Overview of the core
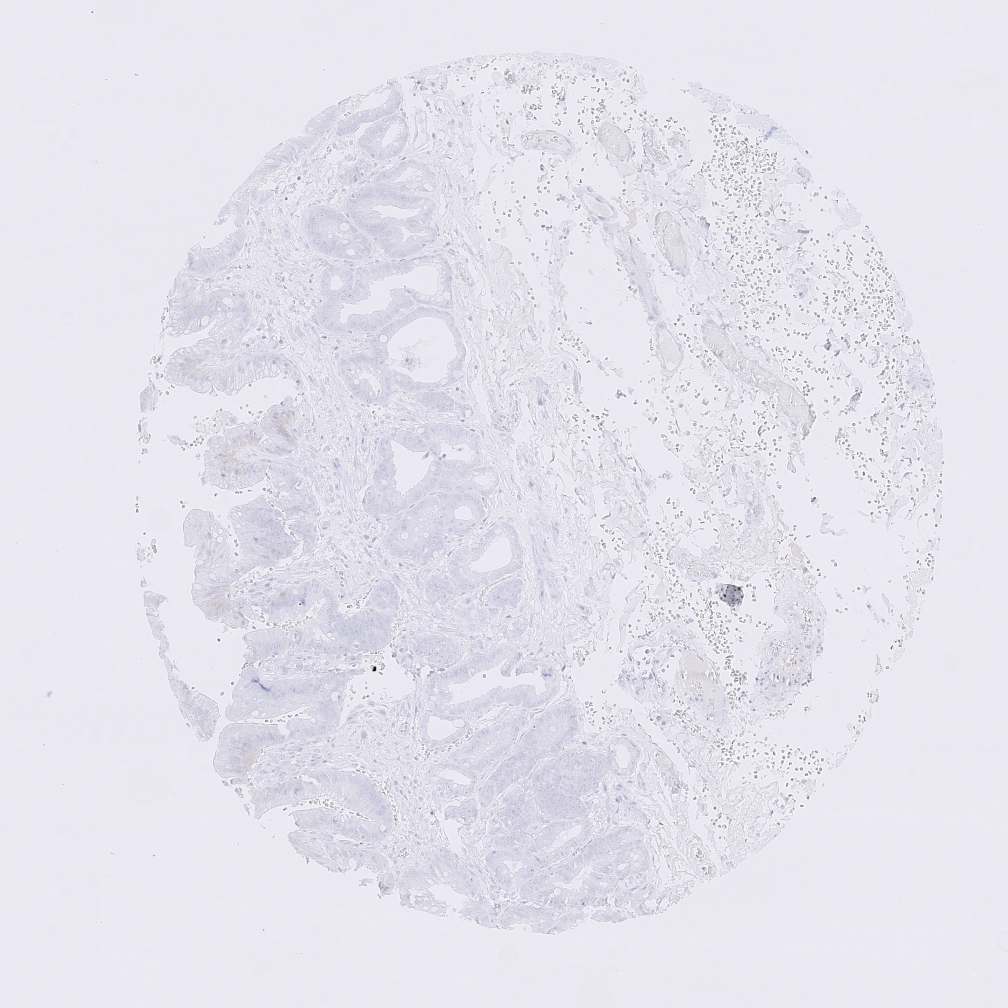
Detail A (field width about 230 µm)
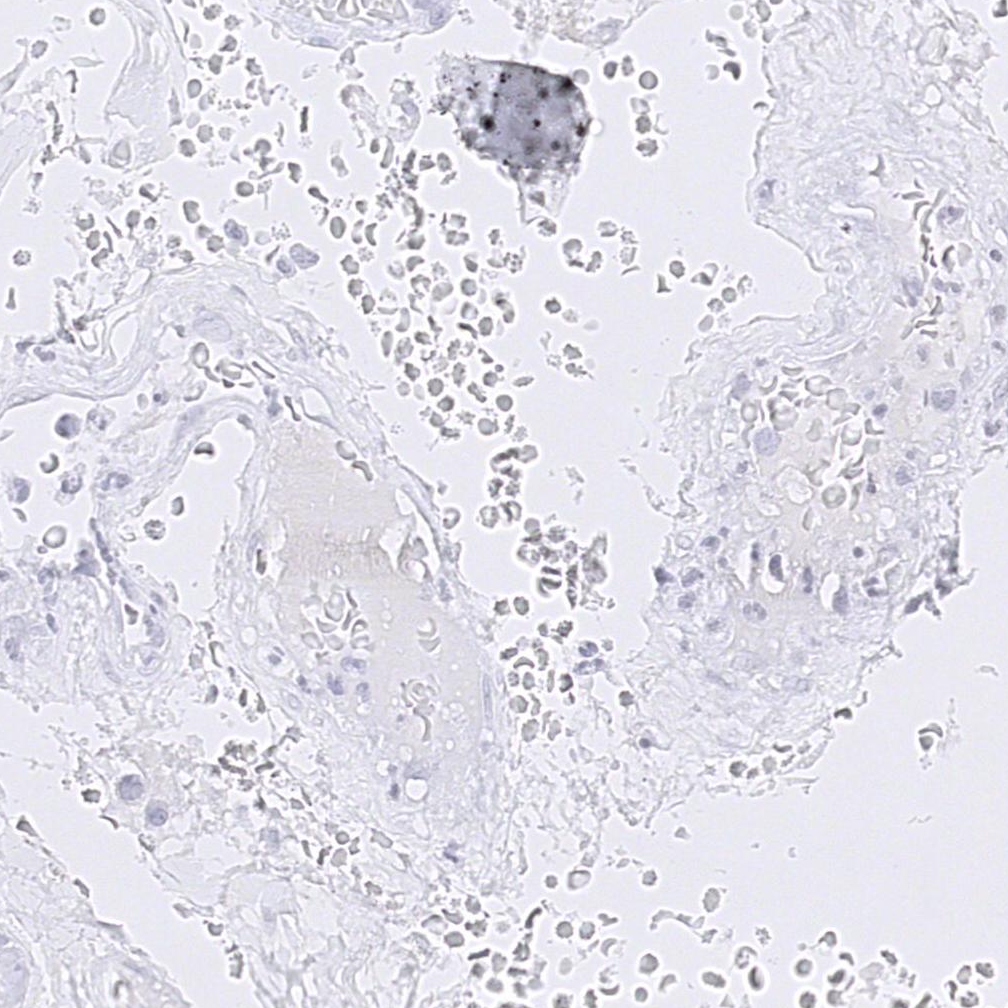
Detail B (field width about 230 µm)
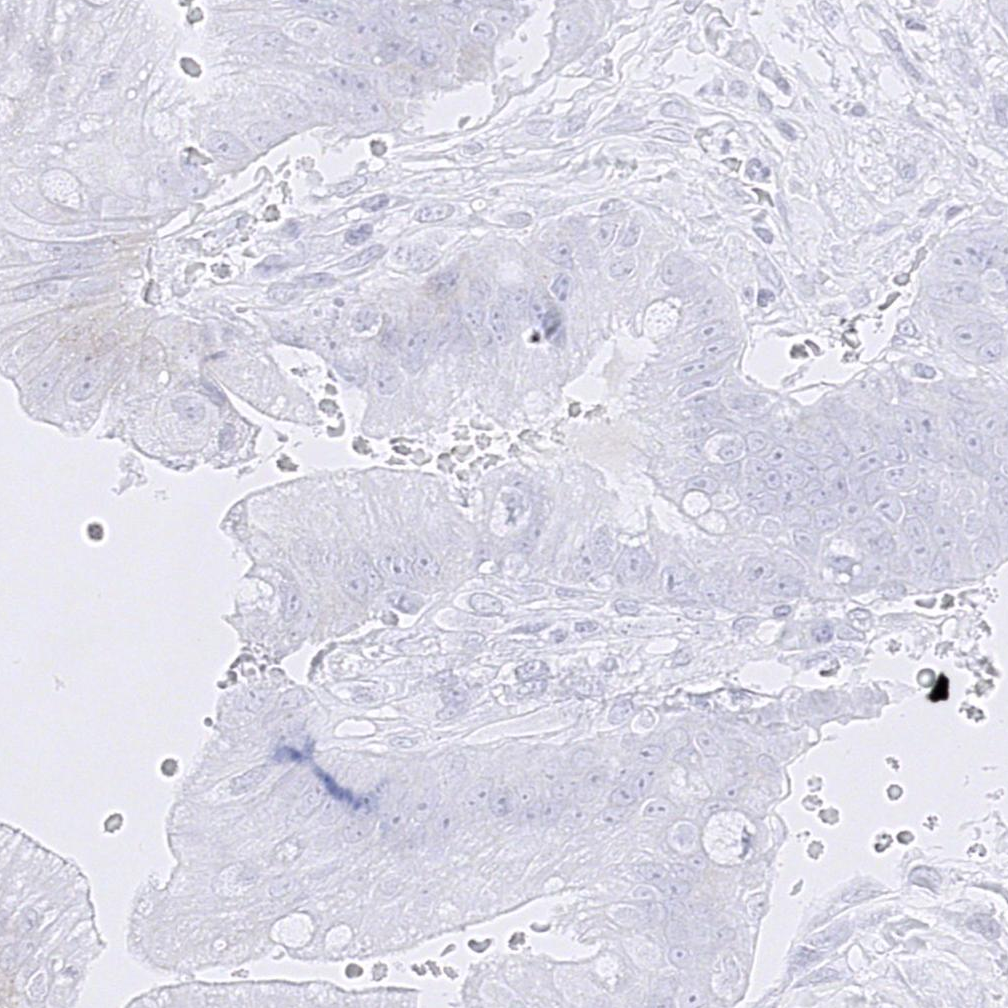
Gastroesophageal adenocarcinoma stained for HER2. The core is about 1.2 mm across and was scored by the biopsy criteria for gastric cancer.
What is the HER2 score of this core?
IHC score 0, defined as no group of 5 or more tumor cells with membrane staining. The result is negative.